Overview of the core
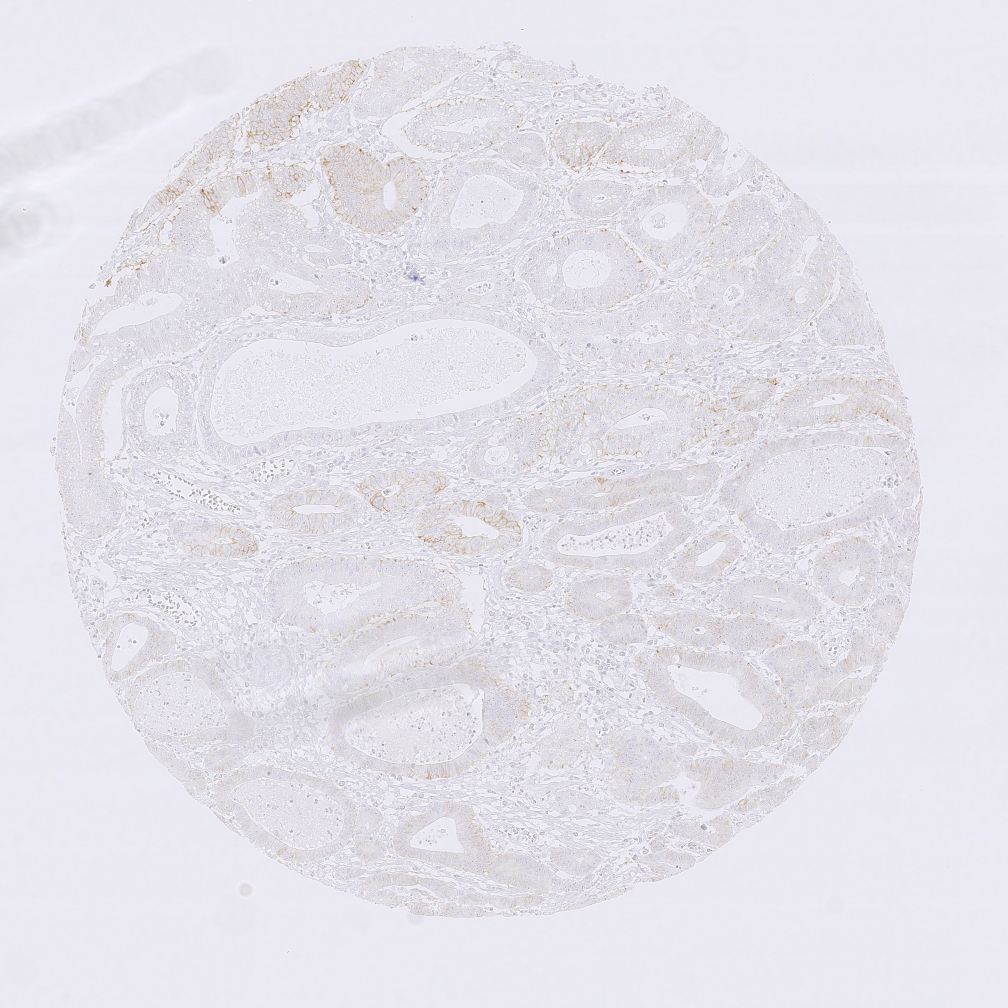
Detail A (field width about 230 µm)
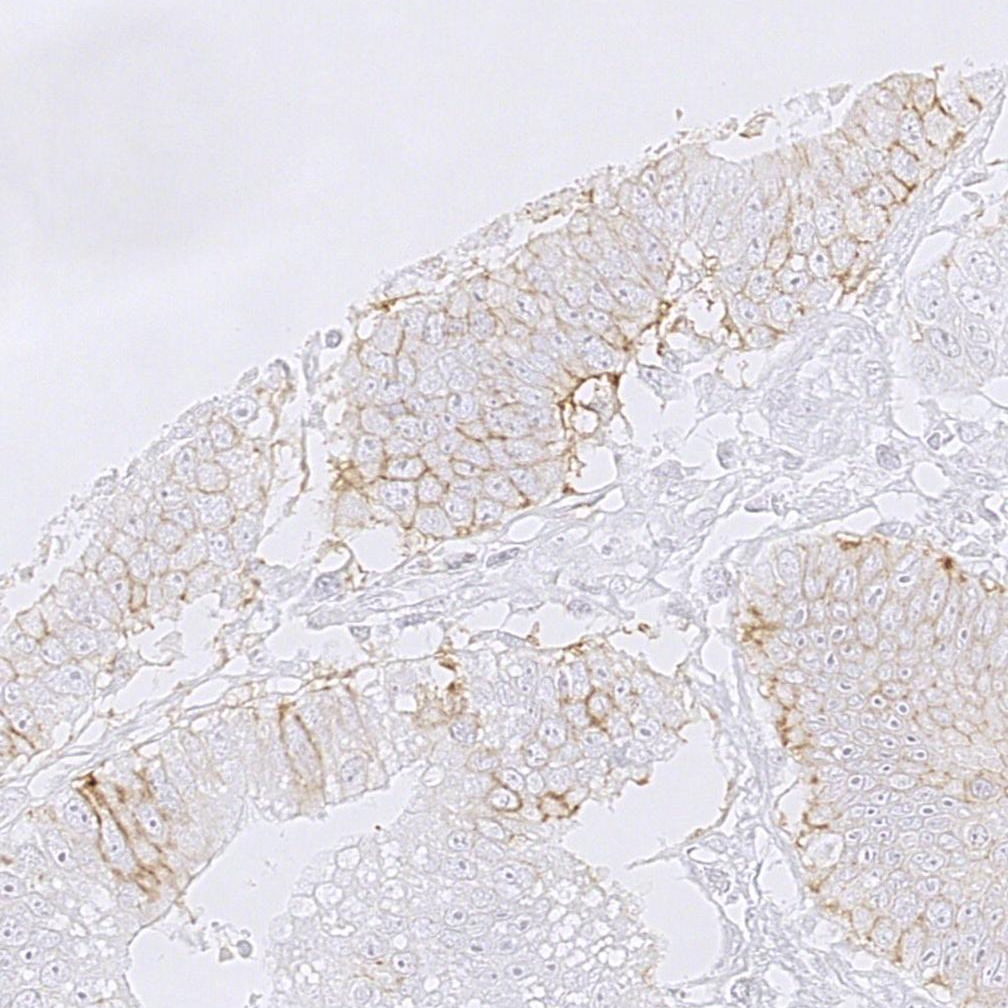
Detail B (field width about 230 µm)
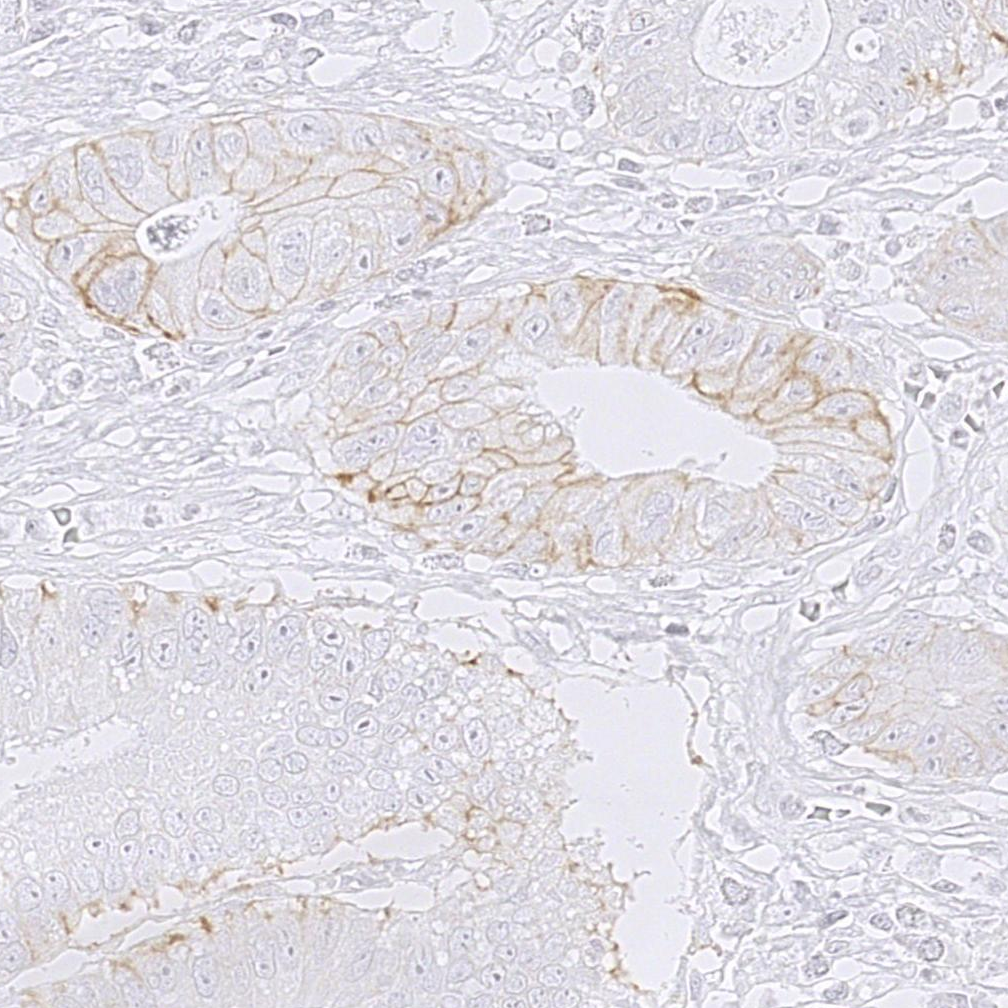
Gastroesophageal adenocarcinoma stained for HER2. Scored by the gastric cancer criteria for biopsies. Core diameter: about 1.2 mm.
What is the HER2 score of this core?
IHC score: 2+ (equivocal).
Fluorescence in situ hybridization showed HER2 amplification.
The final HER2 status is positive.